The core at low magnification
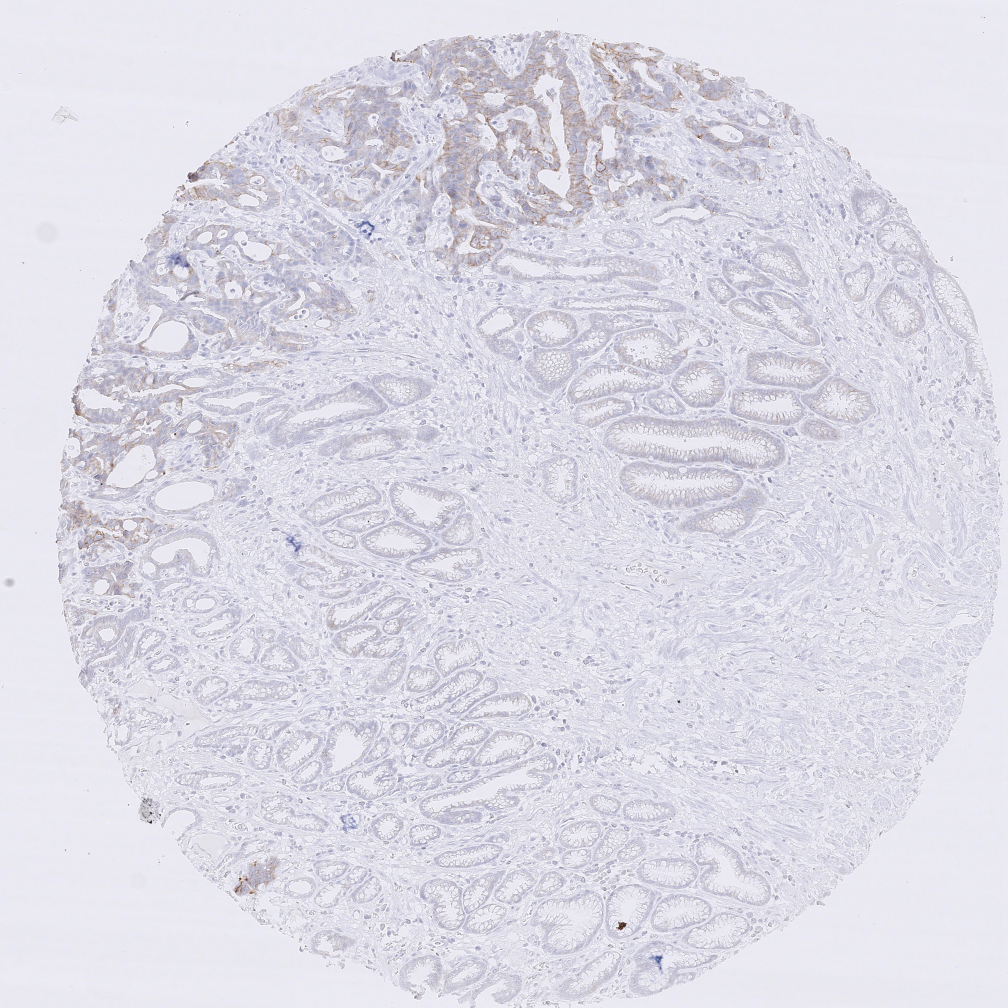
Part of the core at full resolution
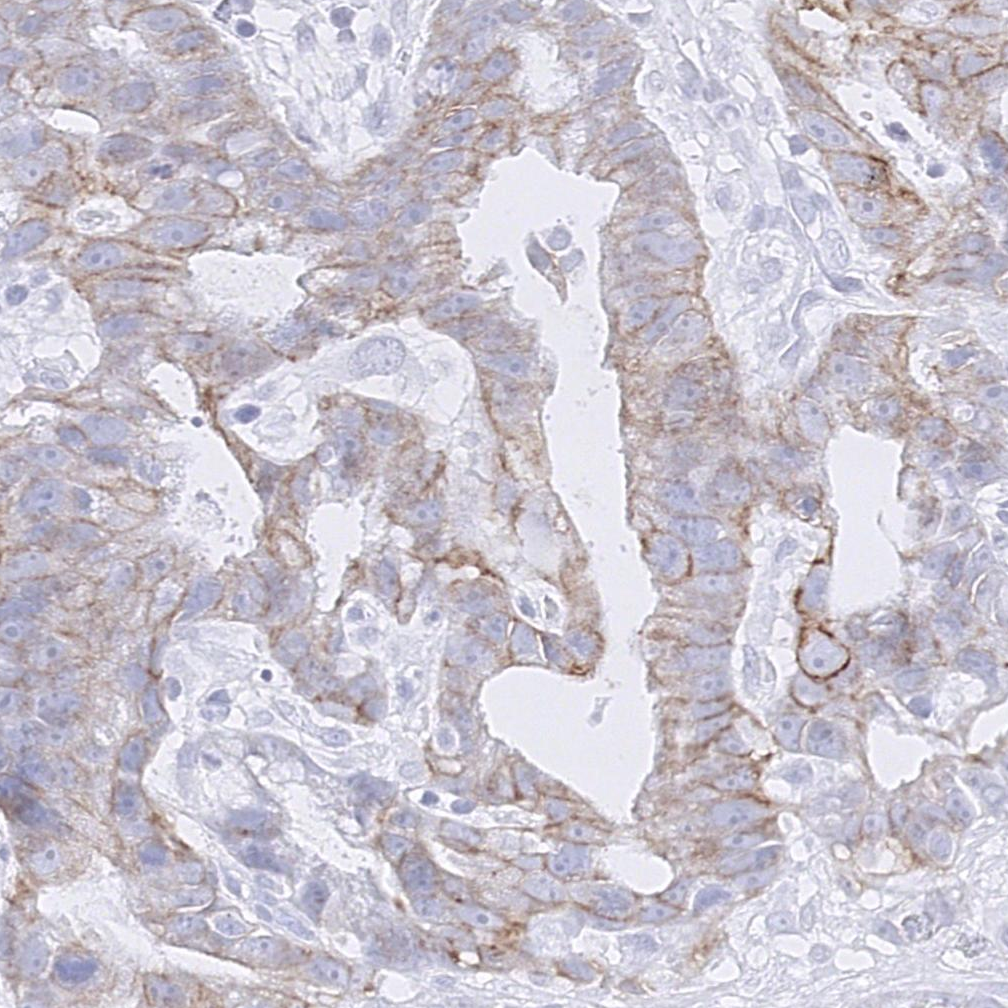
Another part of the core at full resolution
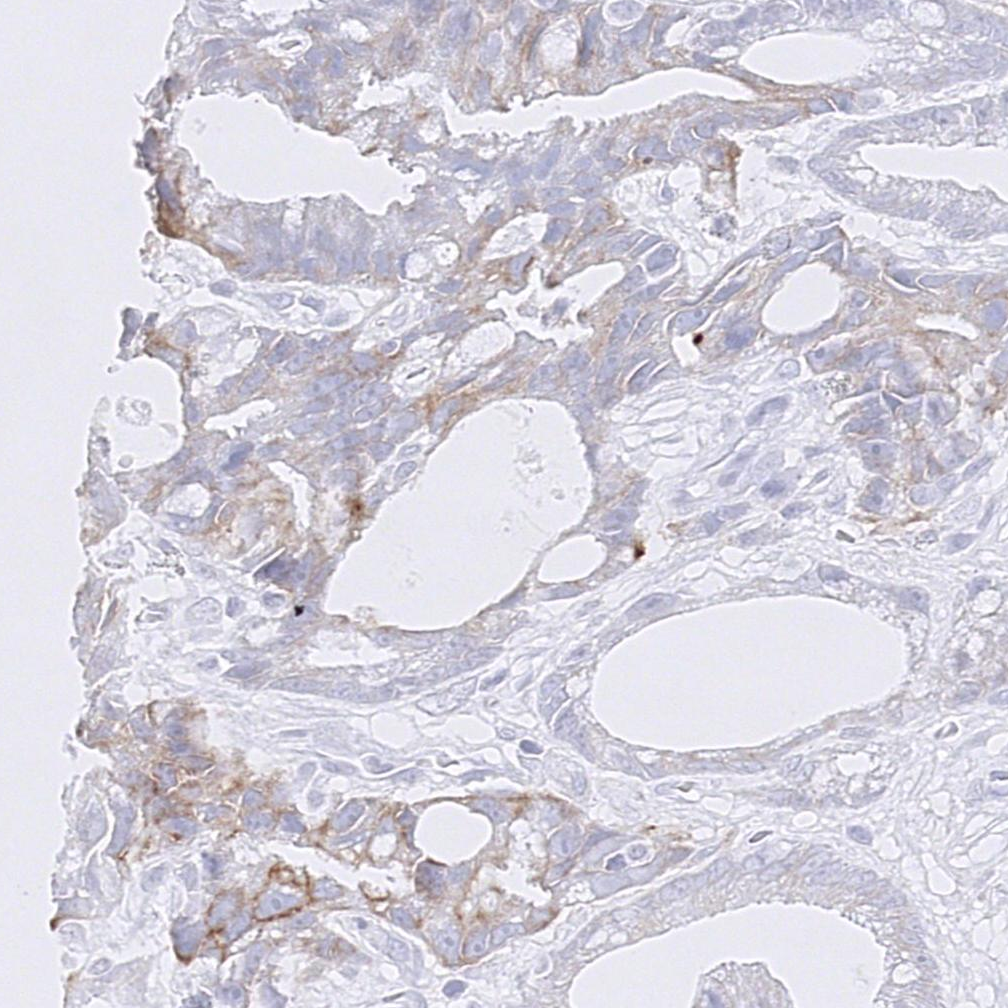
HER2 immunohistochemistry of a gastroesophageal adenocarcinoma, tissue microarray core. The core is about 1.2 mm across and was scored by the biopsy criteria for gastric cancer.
{"her2_score": "1+", "interpretation": "negative"}